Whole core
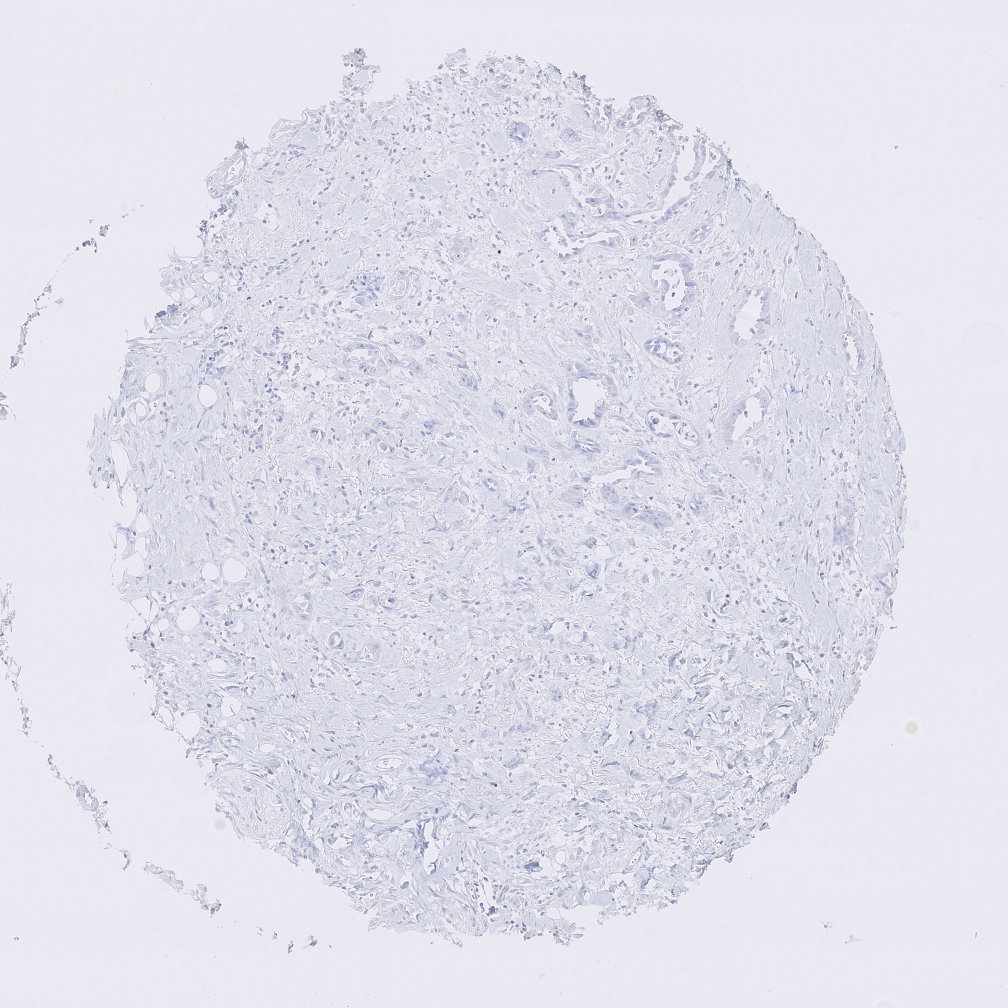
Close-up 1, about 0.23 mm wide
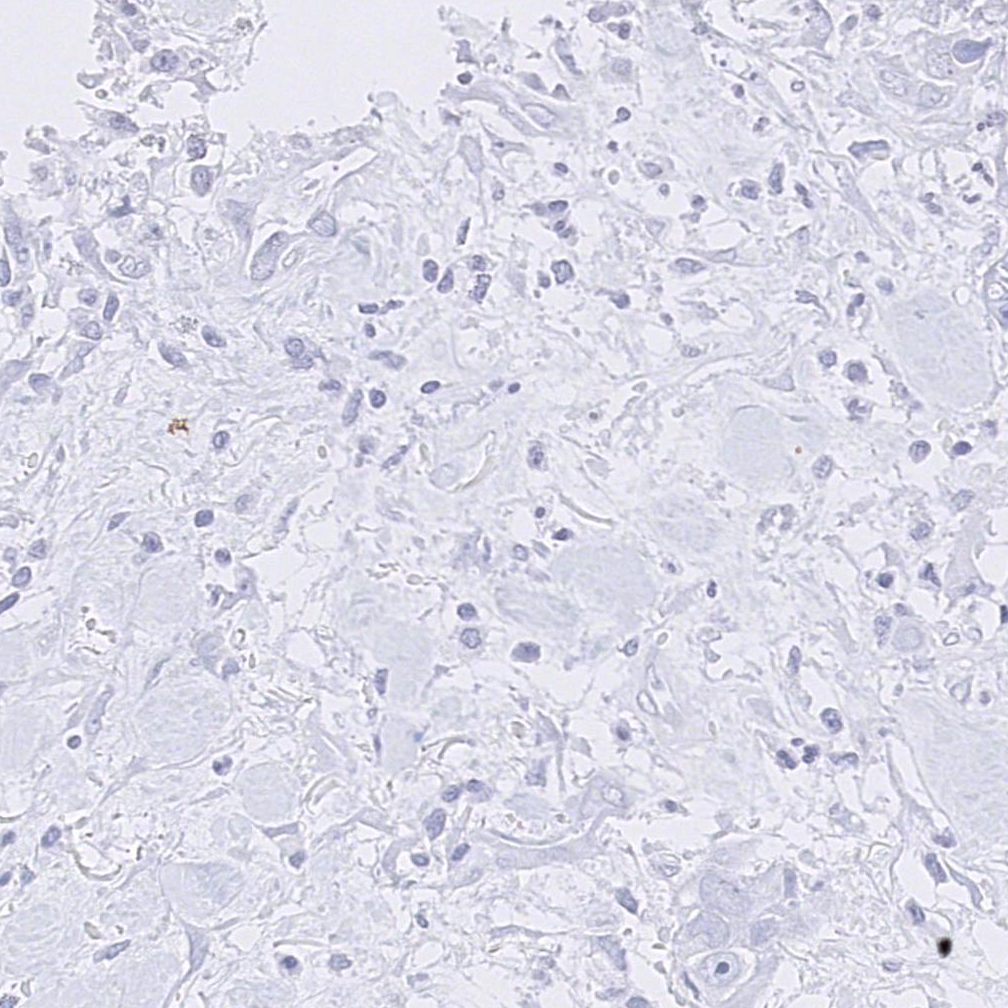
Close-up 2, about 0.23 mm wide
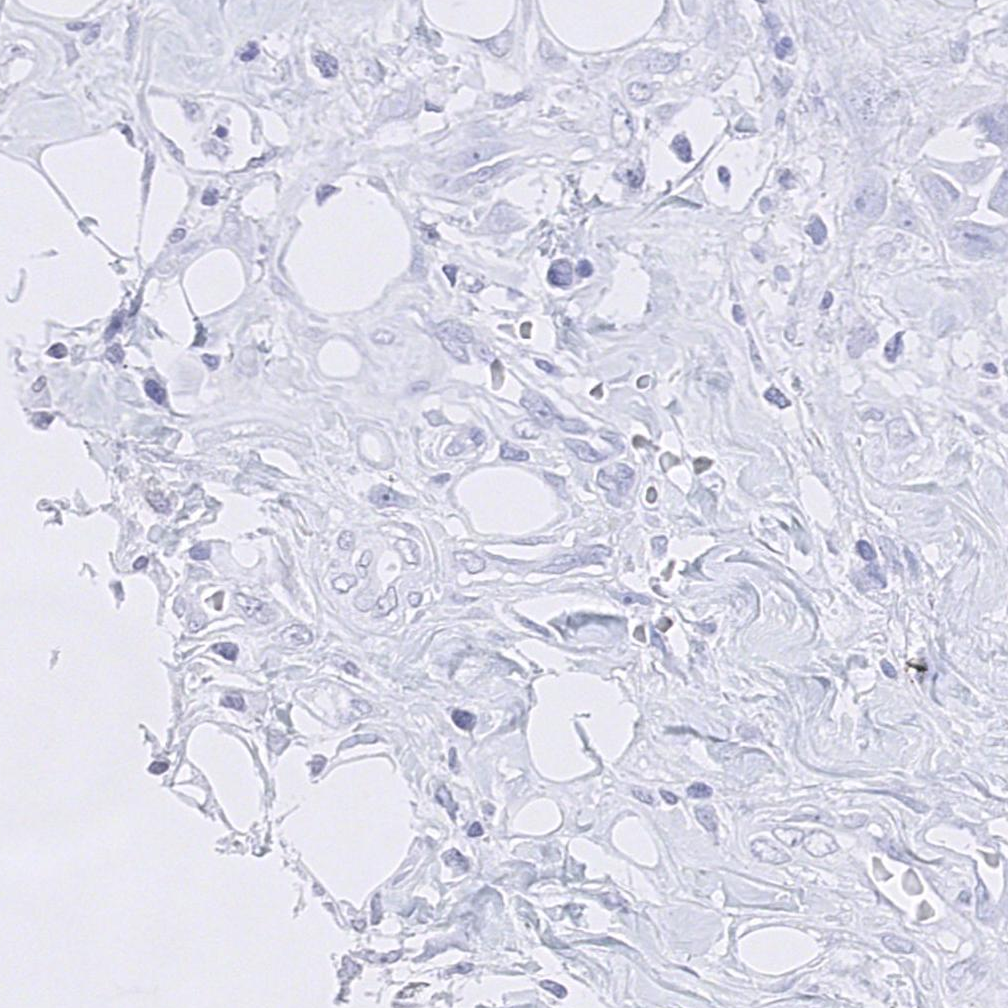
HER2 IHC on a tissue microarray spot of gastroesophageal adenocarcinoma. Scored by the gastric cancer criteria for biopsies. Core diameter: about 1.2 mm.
HER2 IHC score: 0
Interpretation: negative